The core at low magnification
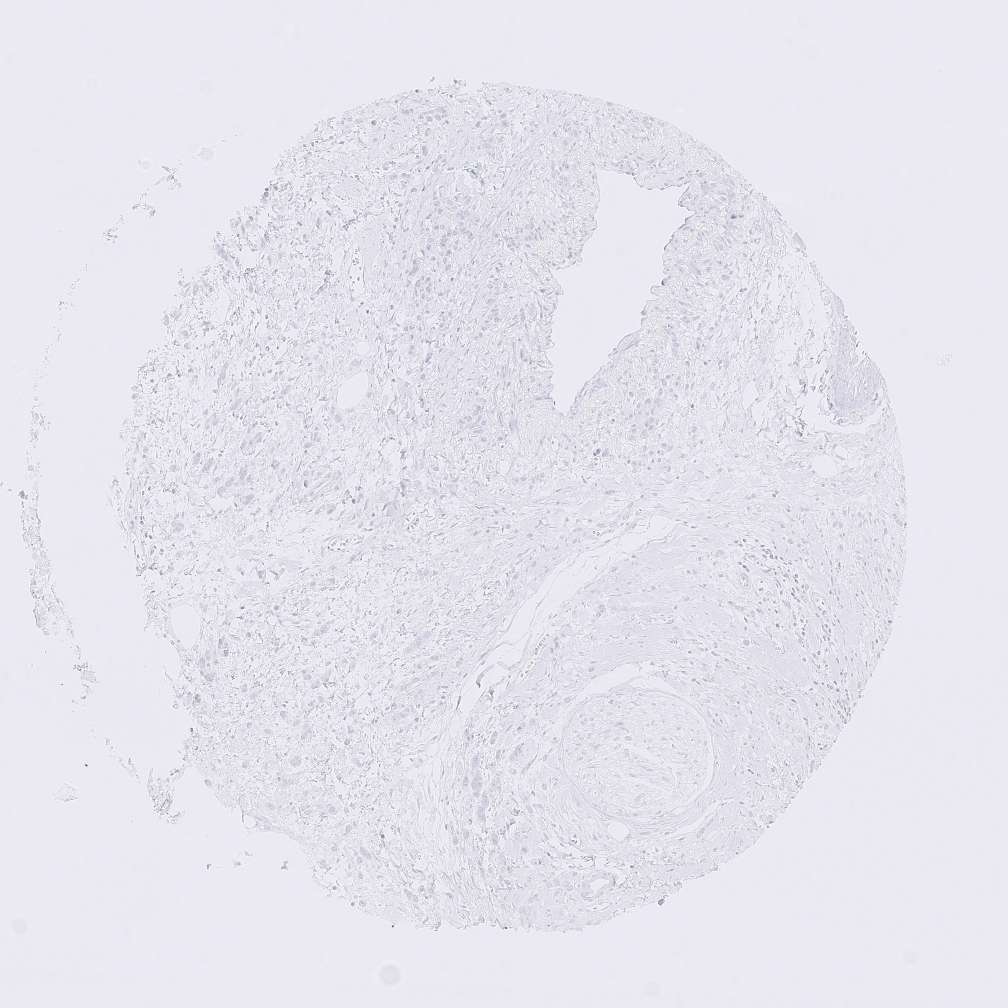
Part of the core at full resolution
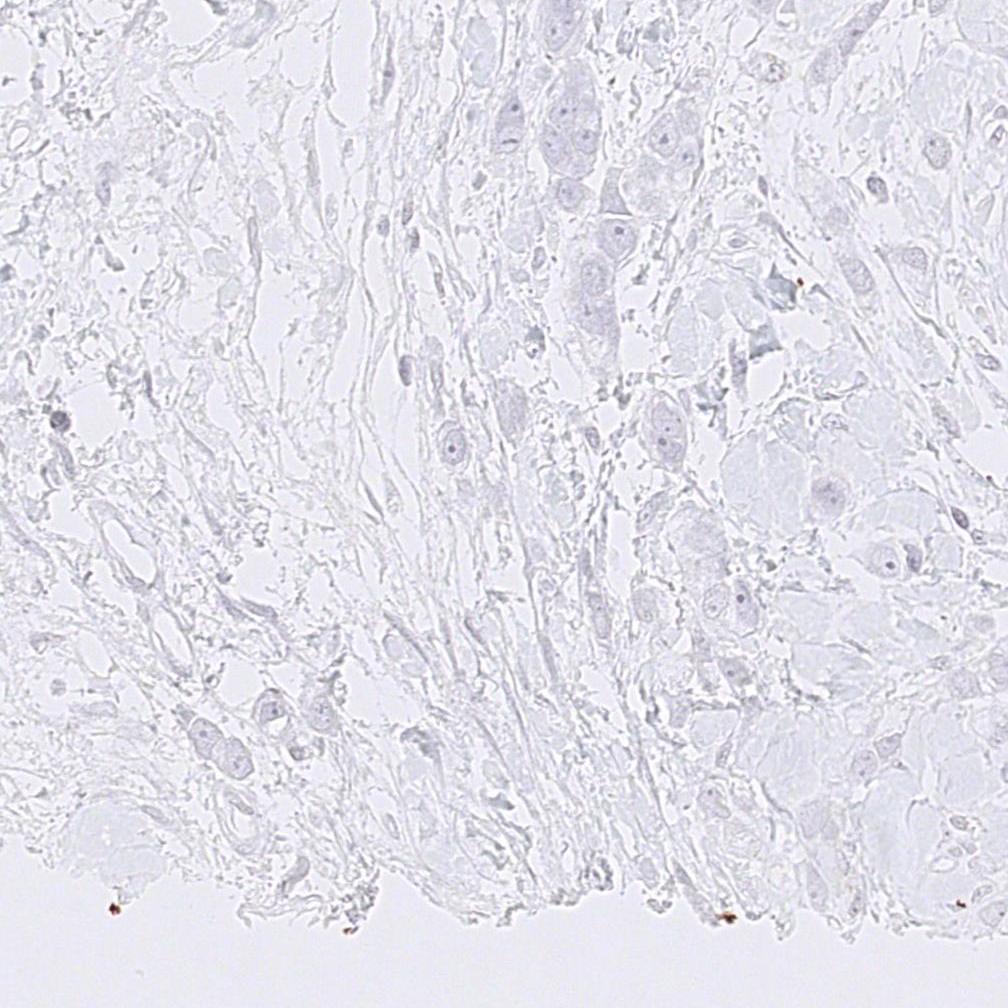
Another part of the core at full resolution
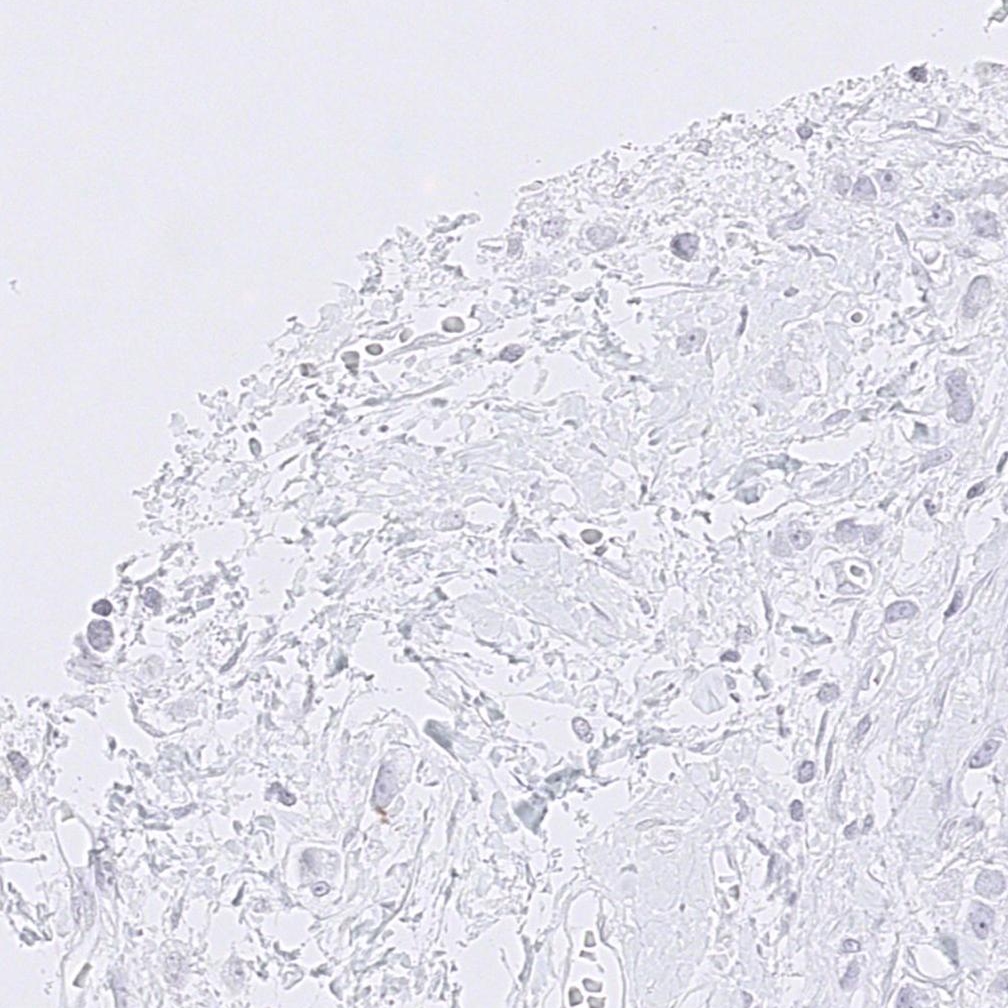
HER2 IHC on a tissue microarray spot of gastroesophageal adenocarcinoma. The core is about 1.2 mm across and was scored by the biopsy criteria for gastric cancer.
IHC score 0, negative.